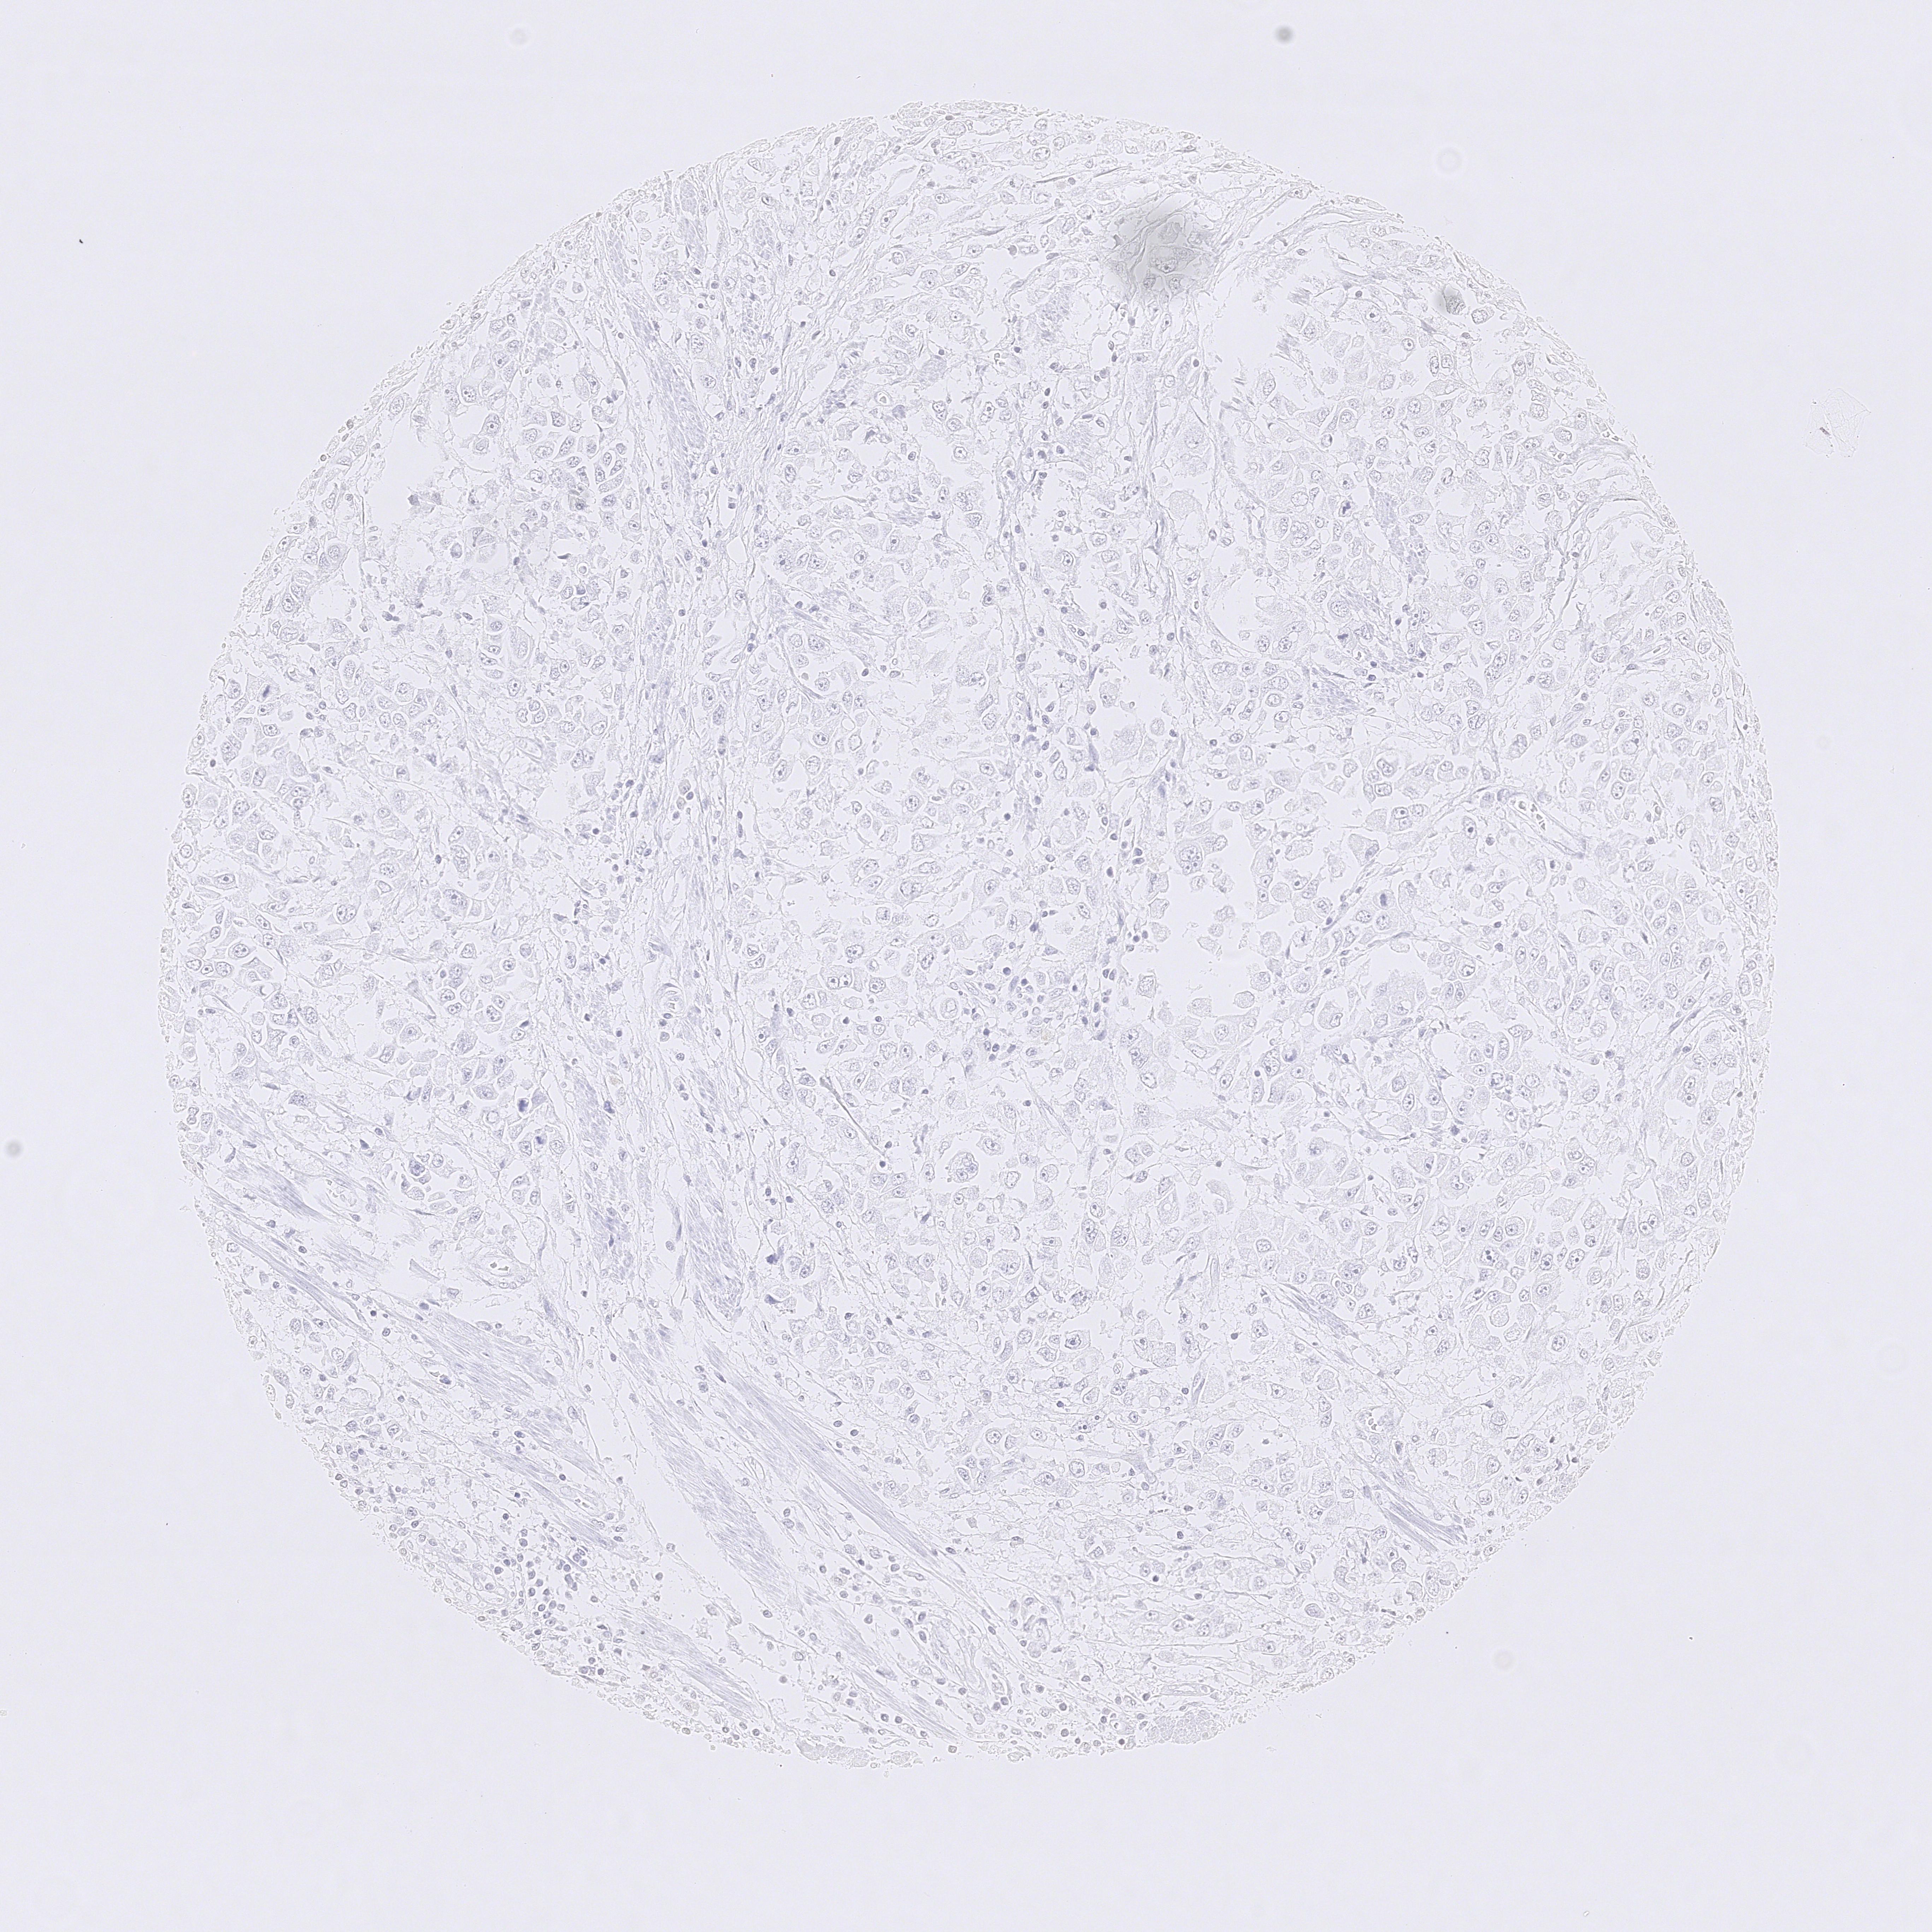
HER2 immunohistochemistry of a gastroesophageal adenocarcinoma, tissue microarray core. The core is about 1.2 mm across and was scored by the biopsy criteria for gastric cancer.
IHC score 0, negative.